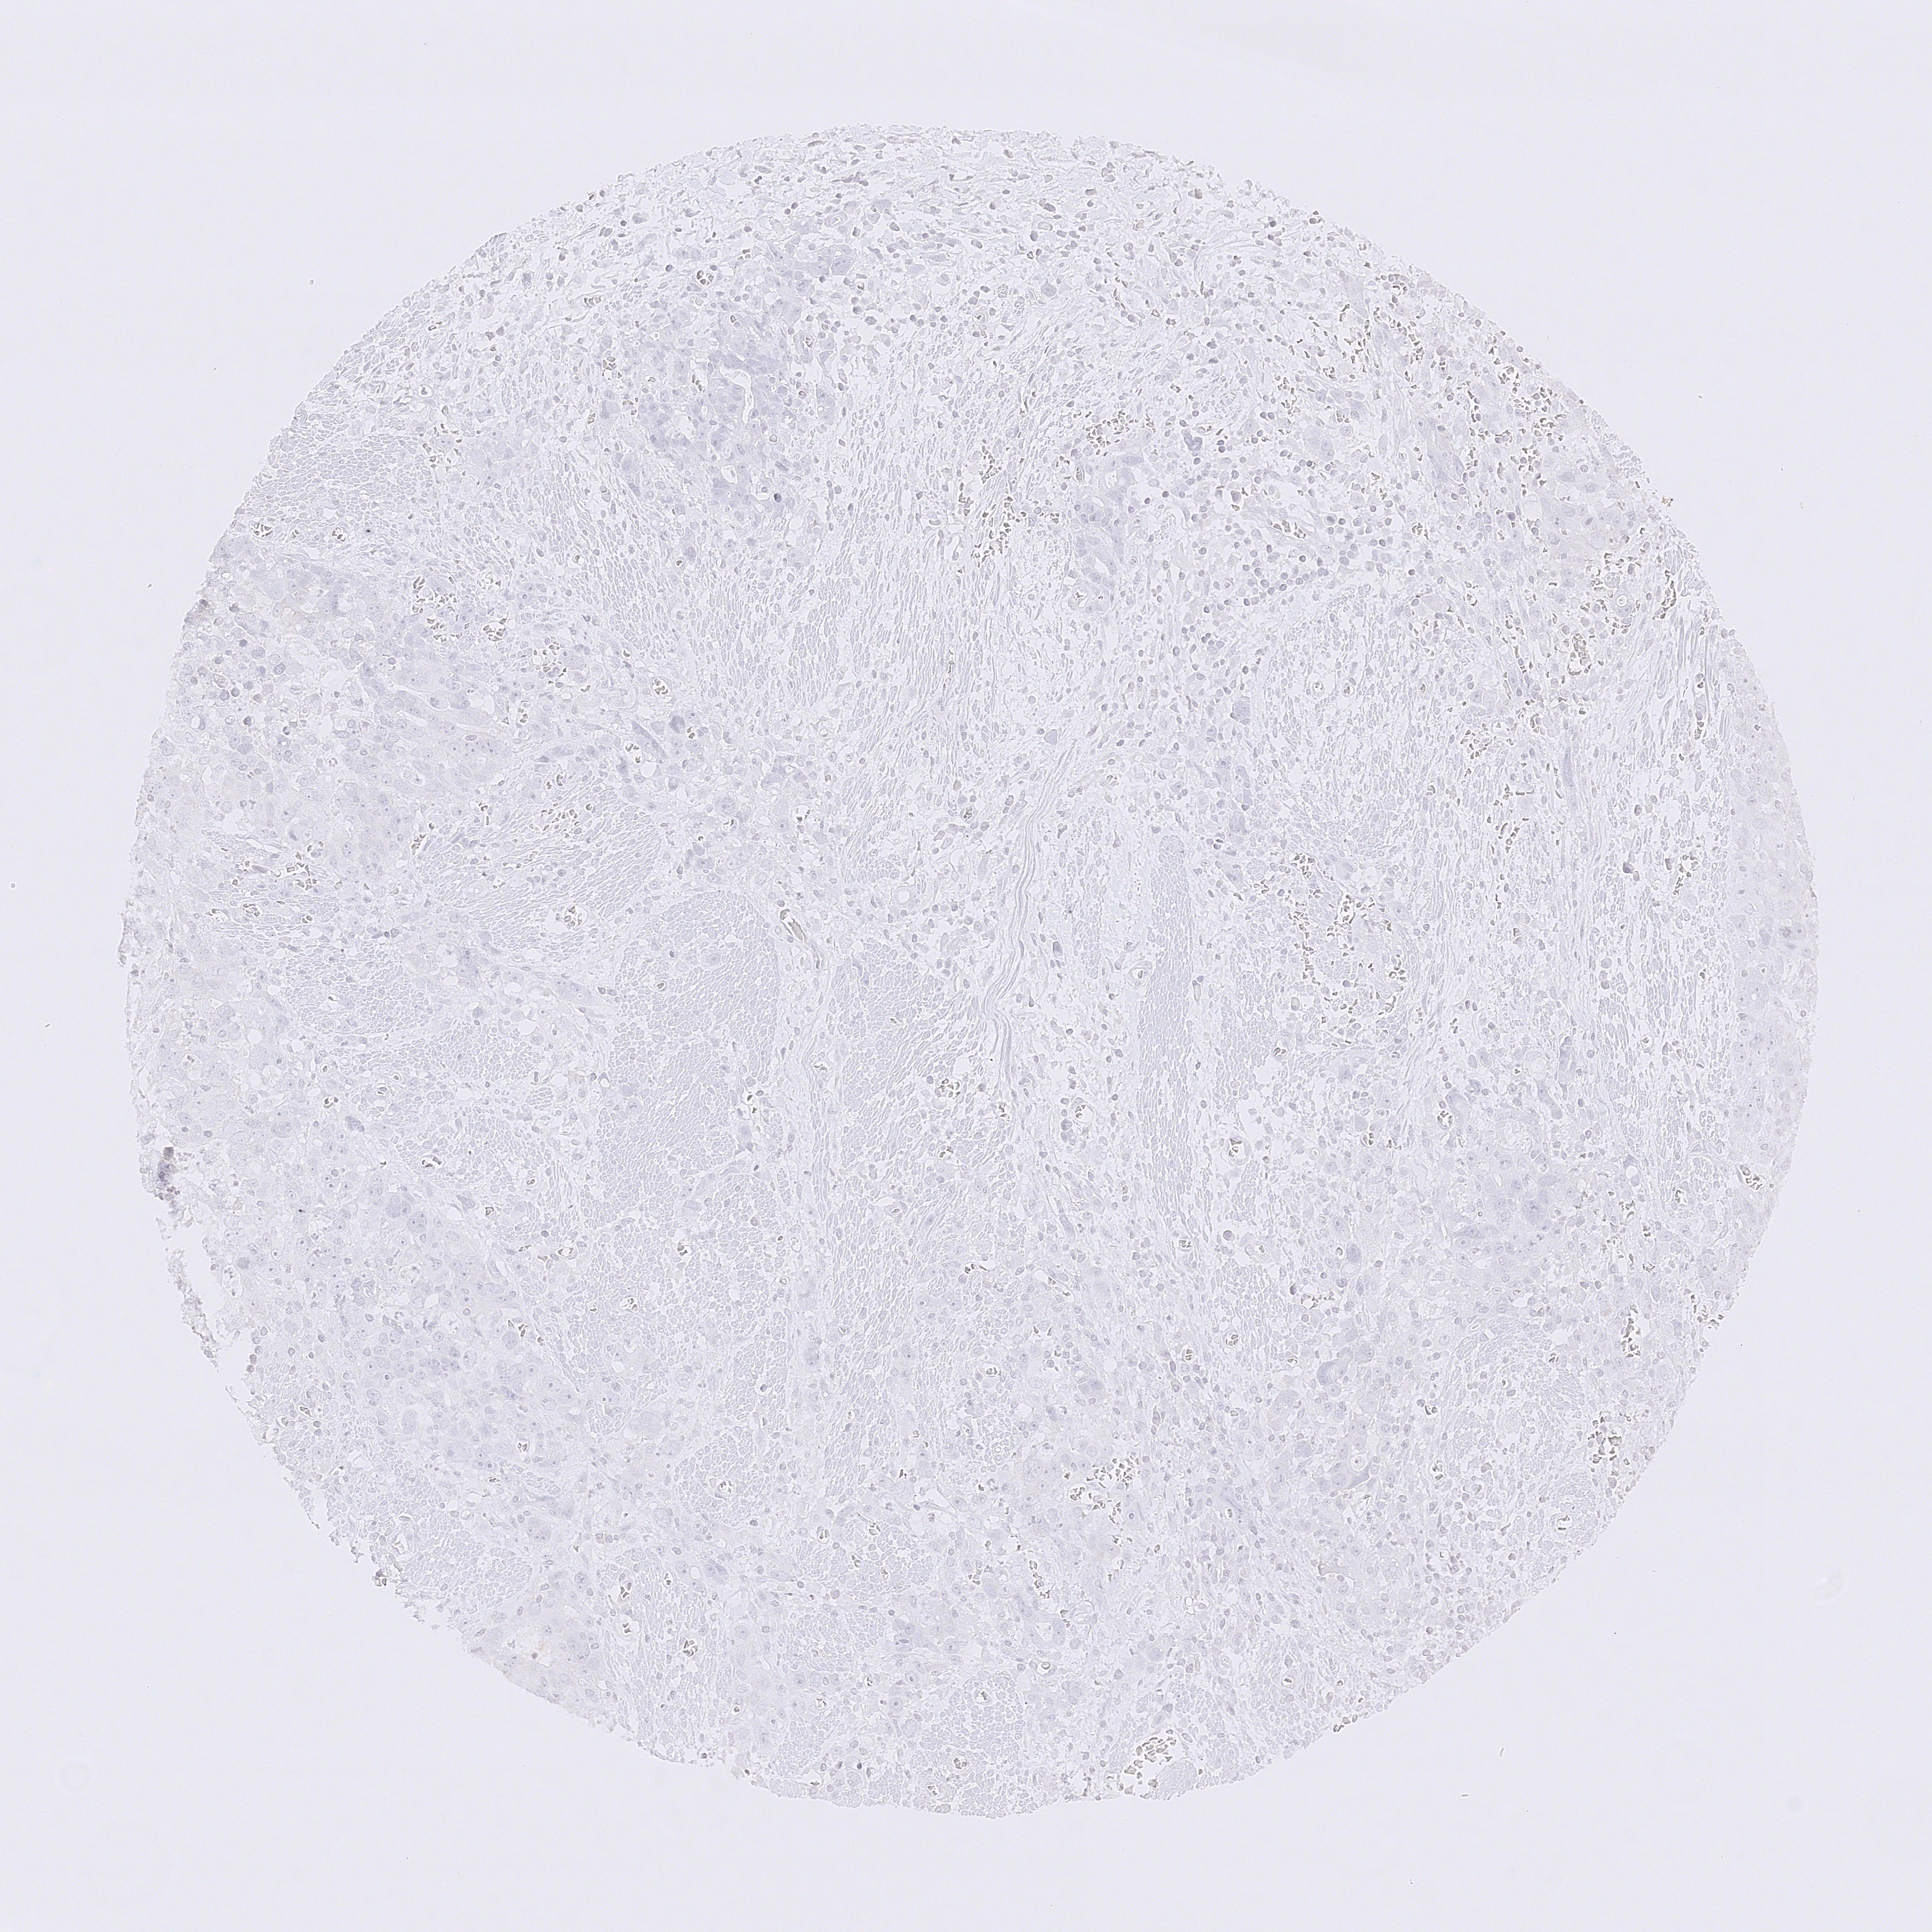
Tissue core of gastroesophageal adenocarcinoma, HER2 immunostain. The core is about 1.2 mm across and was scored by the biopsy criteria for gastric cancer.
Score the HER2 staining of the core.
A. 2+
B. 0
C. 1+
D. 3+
B. 0